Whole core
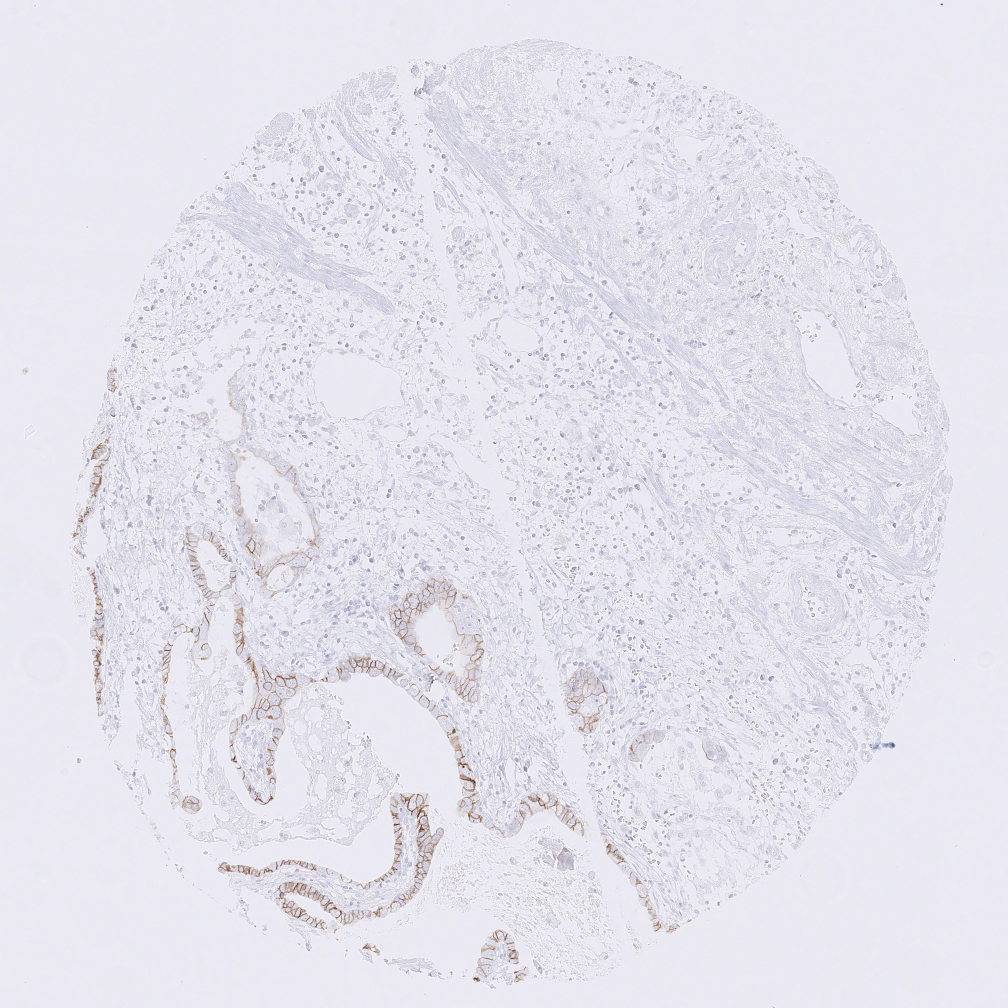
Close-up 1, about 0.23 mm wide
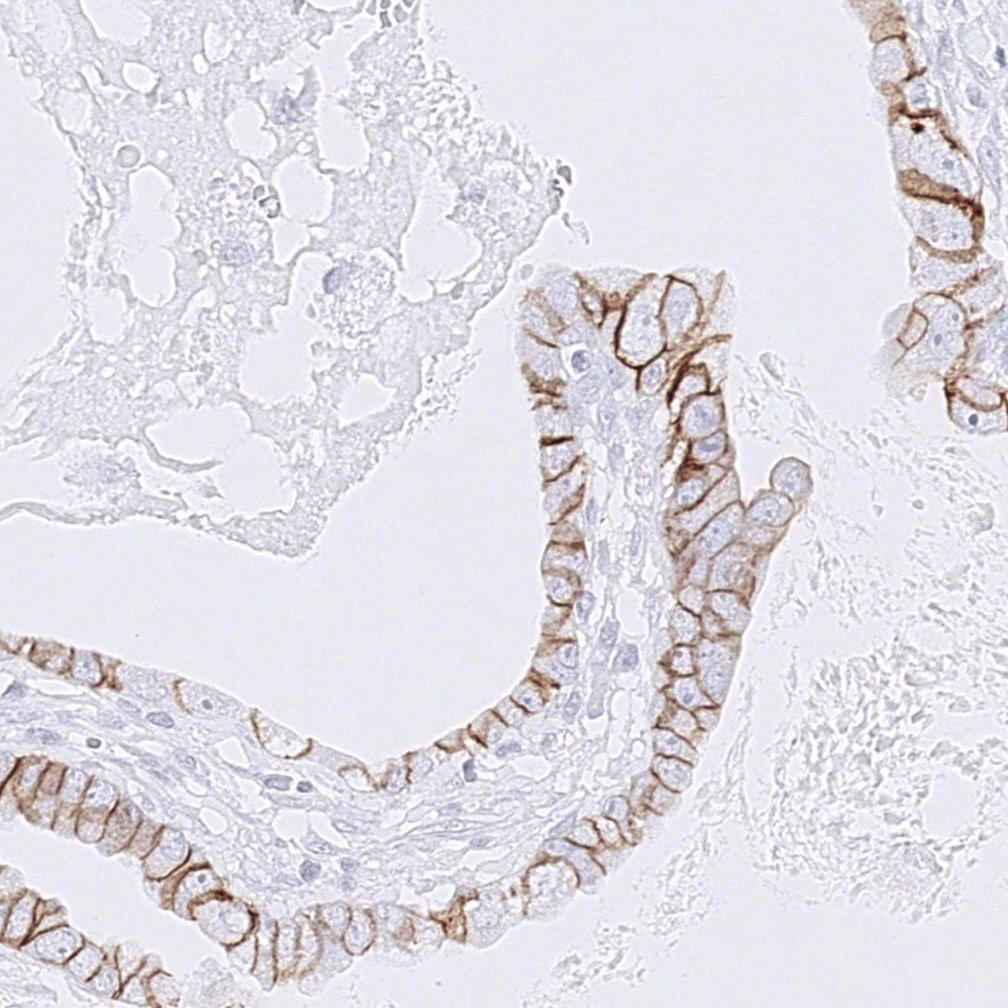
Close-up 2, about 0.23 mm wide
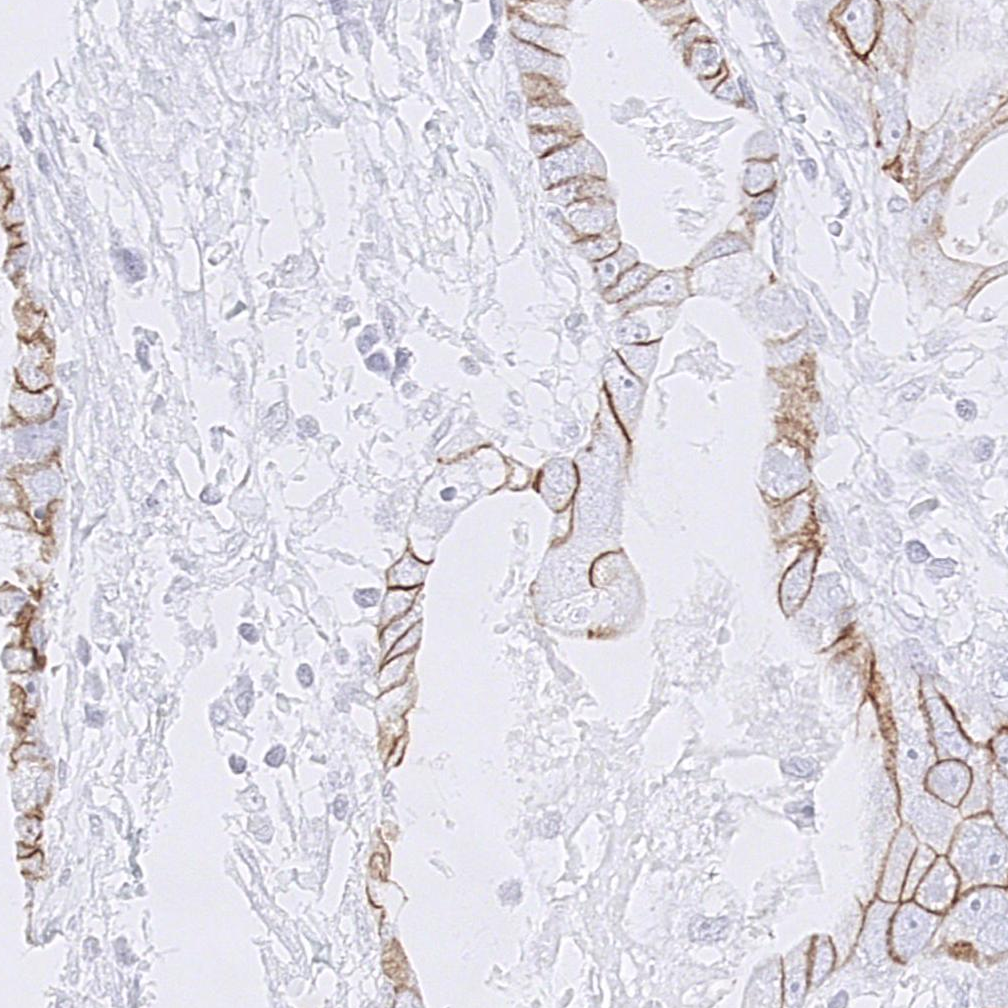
Tissue core of gastroesophageal adenocarcinoma, HER2 immunostain.
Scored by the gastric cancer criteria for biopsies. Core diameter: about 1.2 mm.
HER2 IHC score: 2+, equivocal. This score means weak to moderate complete, basolateral or lateral membrane staining in a group of at least 5 tumor cells.
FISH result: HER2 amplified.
IHC 2+ with this result gives a final HER2 status of positive.